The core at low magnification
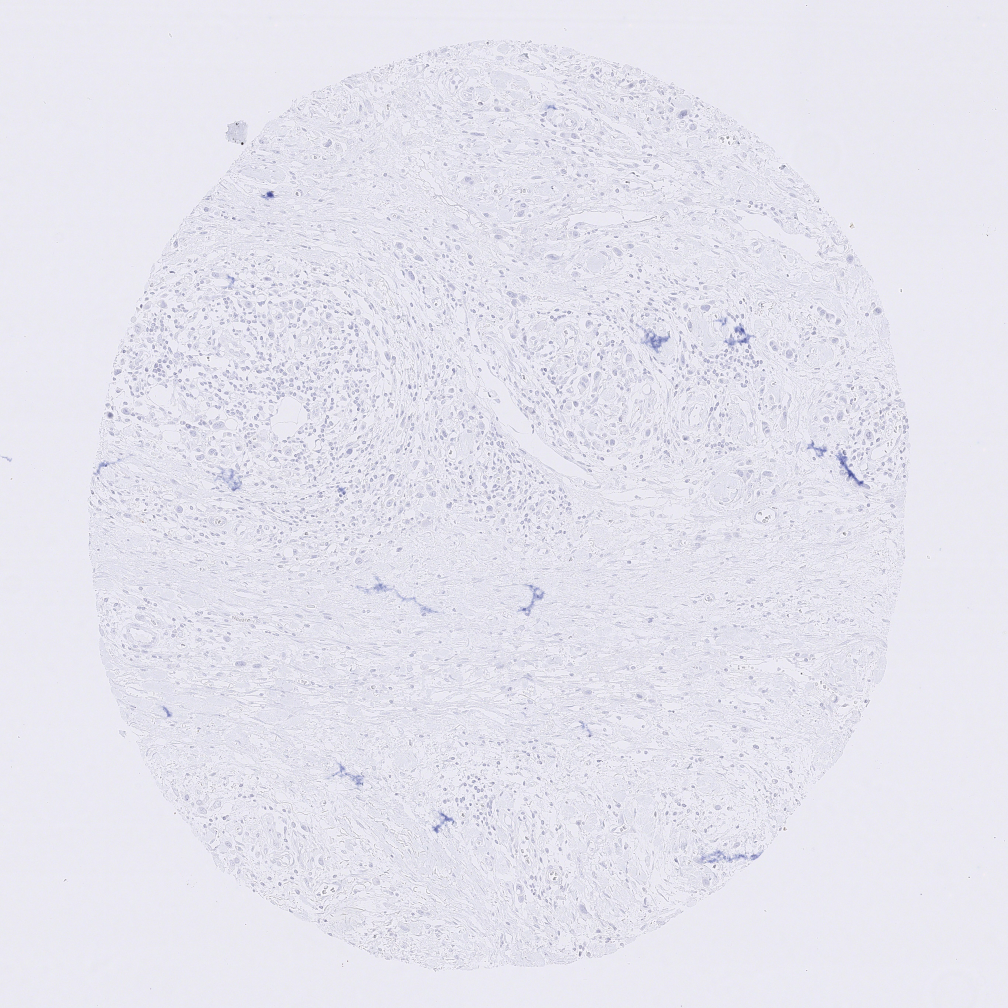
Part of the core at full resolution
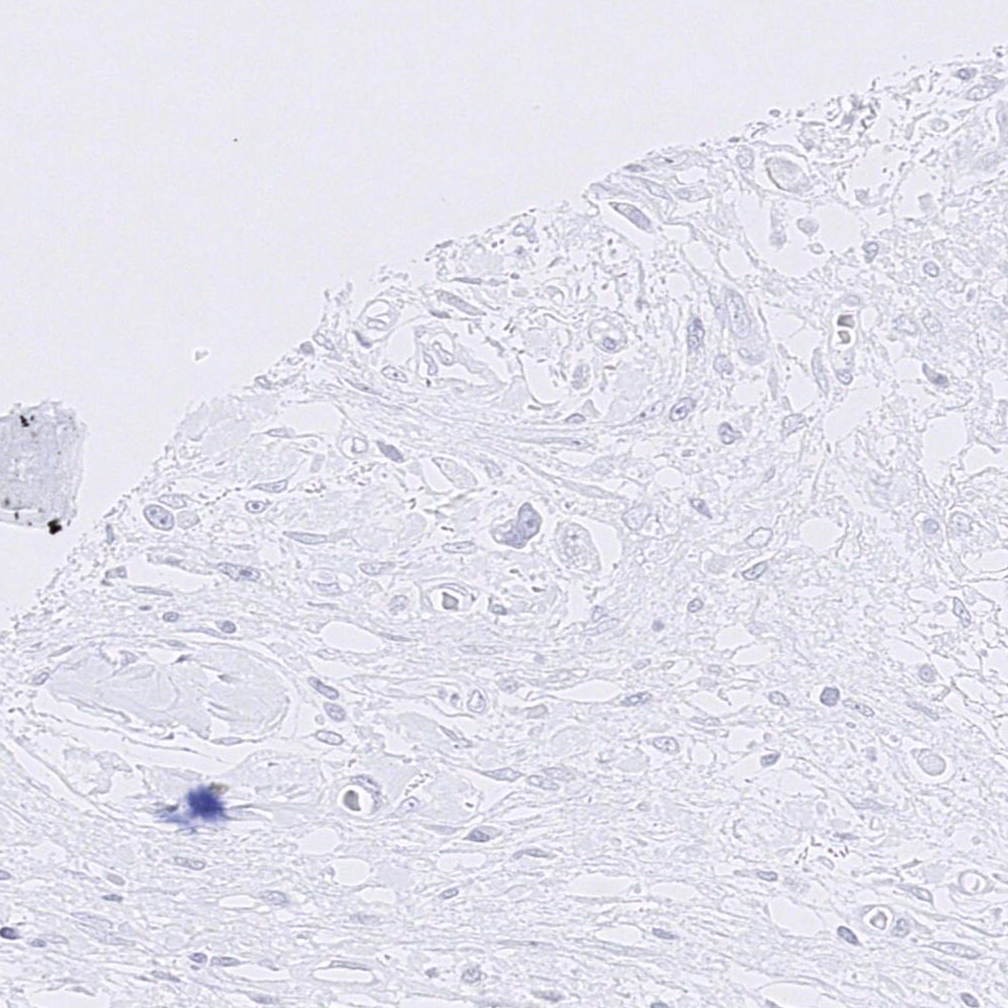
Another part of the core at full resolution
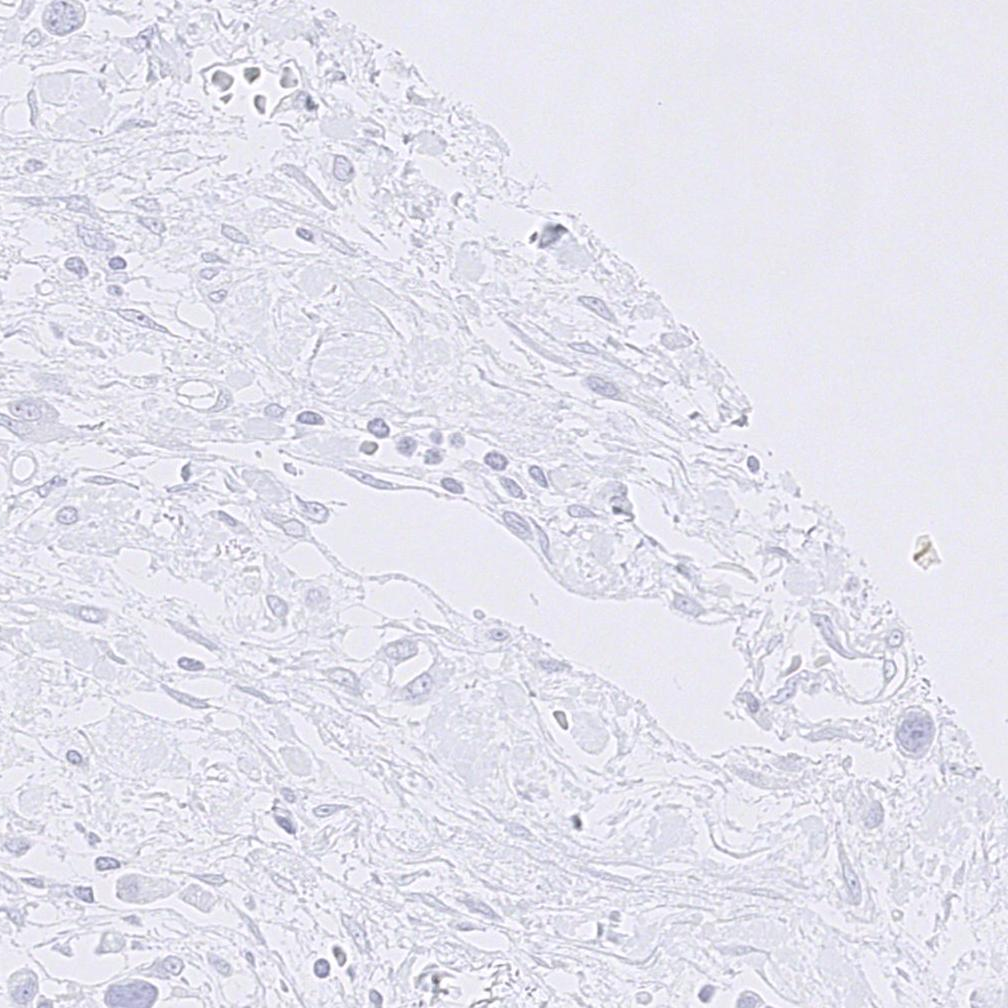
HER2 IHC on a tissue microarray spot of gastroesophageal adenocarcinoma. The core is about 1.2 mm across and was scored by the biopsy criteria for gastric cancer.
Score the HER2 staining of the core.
HER2 score 0, defined as no group of 5 or more tumor cells with membrane staining. The result is negative.